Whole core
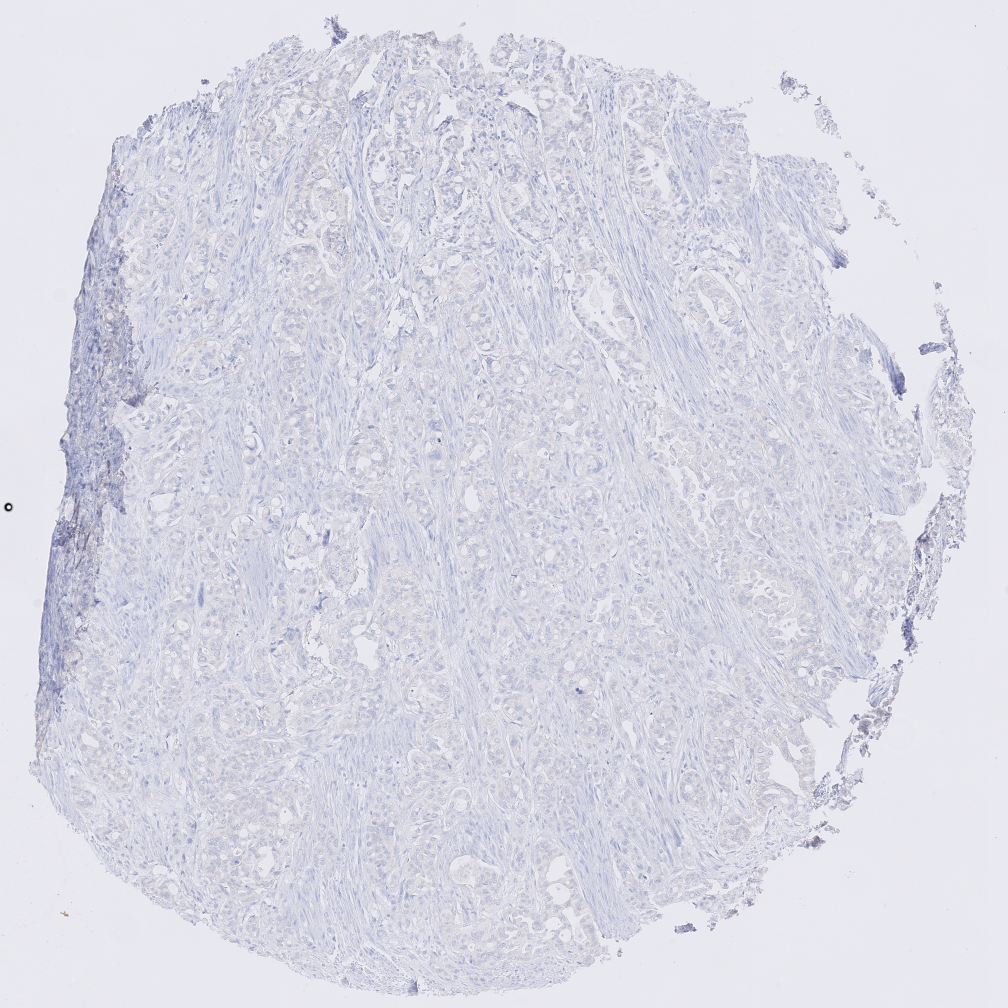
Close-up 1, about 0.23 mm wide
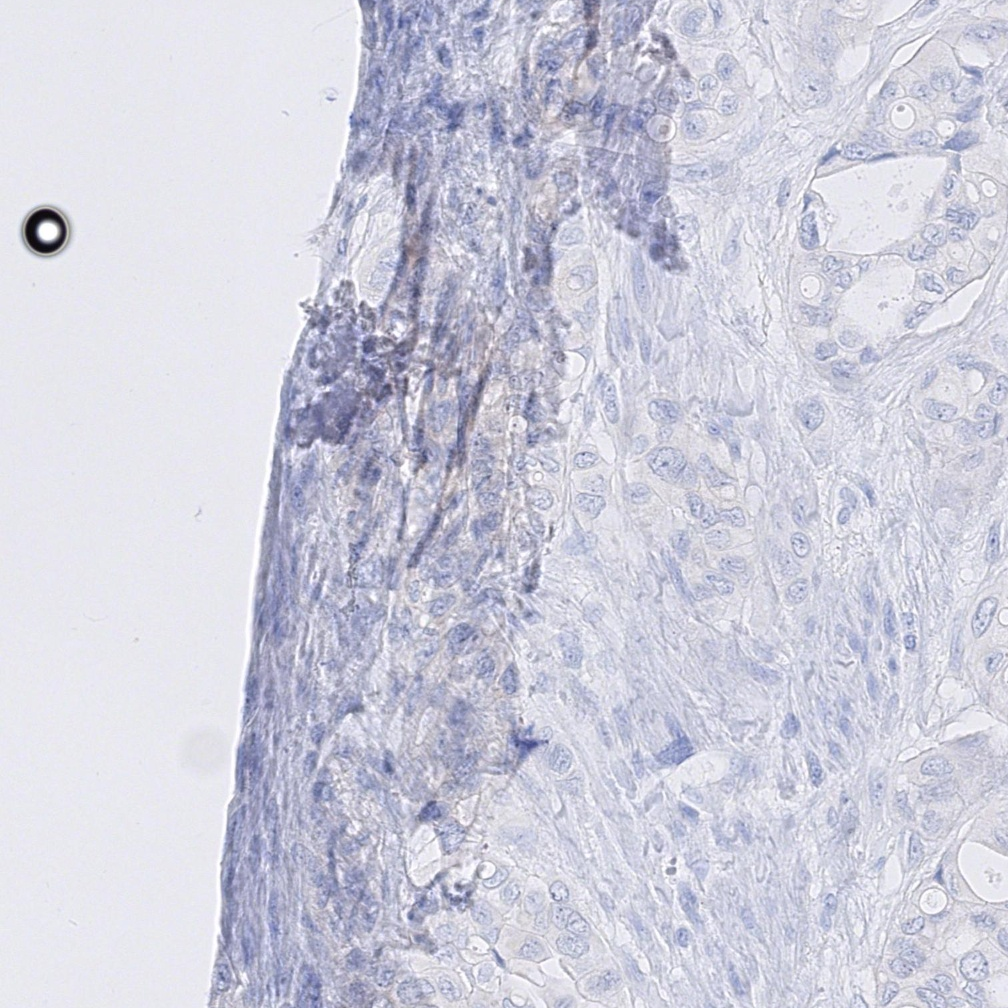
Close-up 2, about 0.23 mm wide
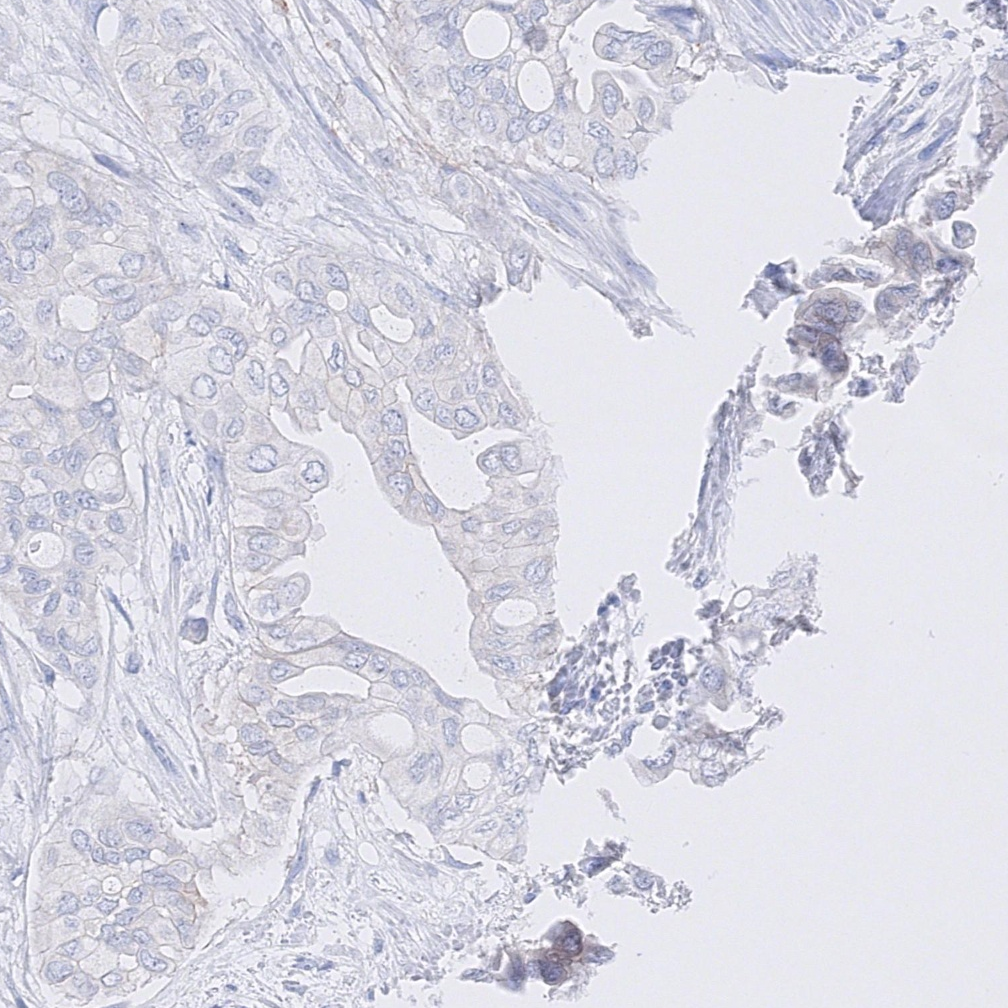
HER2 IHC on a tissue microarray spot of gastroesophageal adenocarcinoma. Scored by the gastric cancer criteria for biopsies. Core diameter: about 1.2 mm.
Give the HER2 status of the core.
This core's HER2 status is negative.